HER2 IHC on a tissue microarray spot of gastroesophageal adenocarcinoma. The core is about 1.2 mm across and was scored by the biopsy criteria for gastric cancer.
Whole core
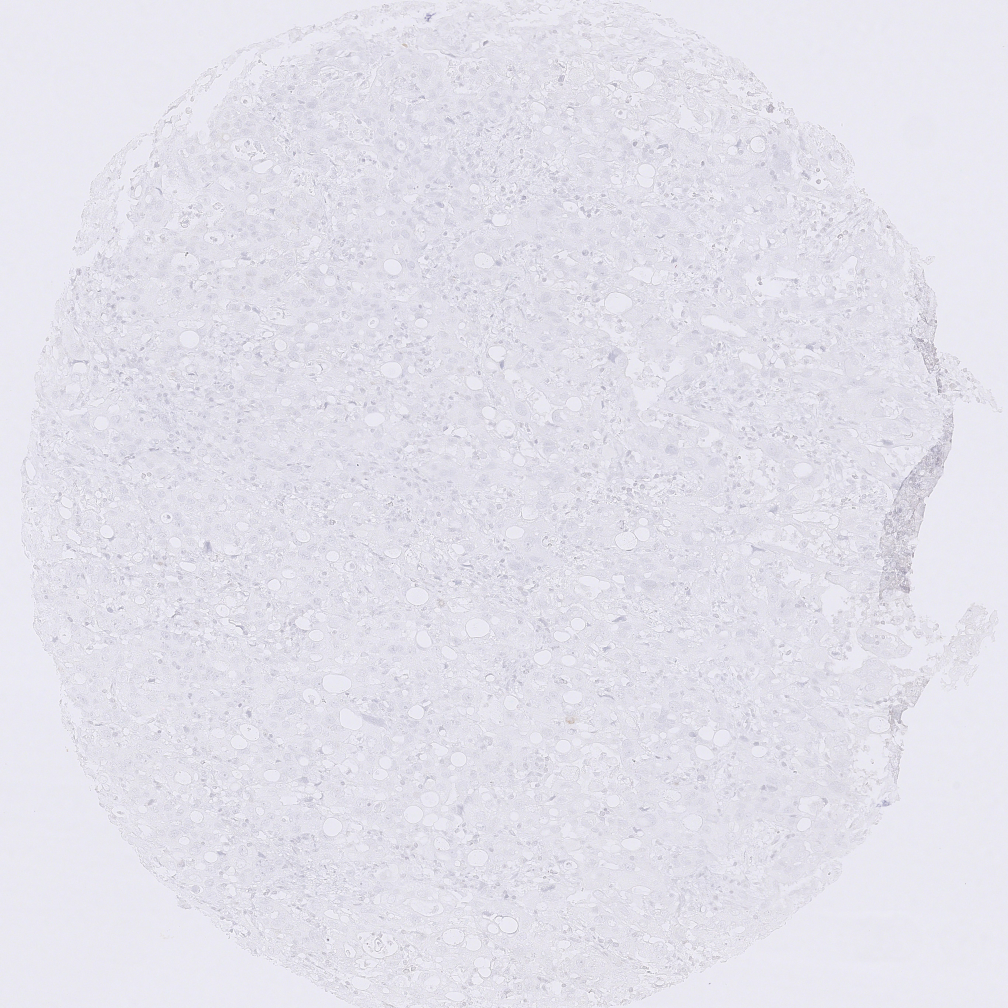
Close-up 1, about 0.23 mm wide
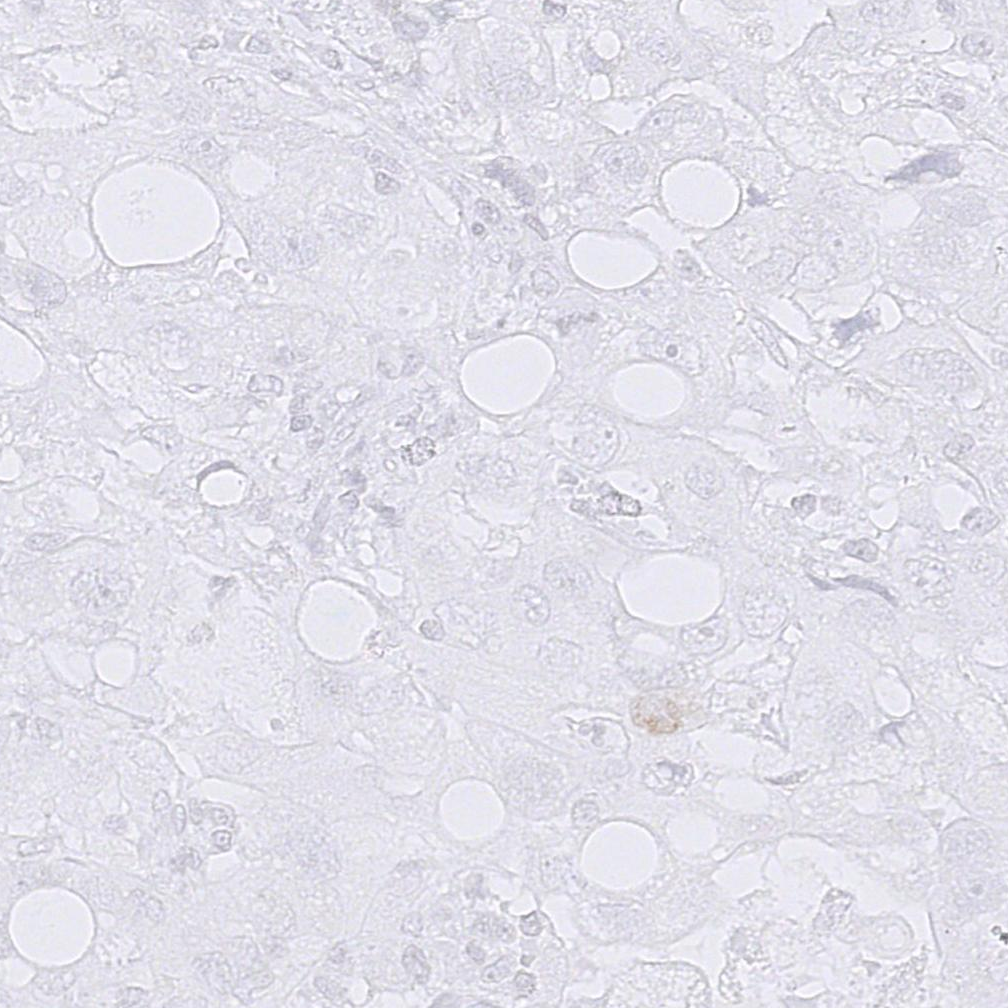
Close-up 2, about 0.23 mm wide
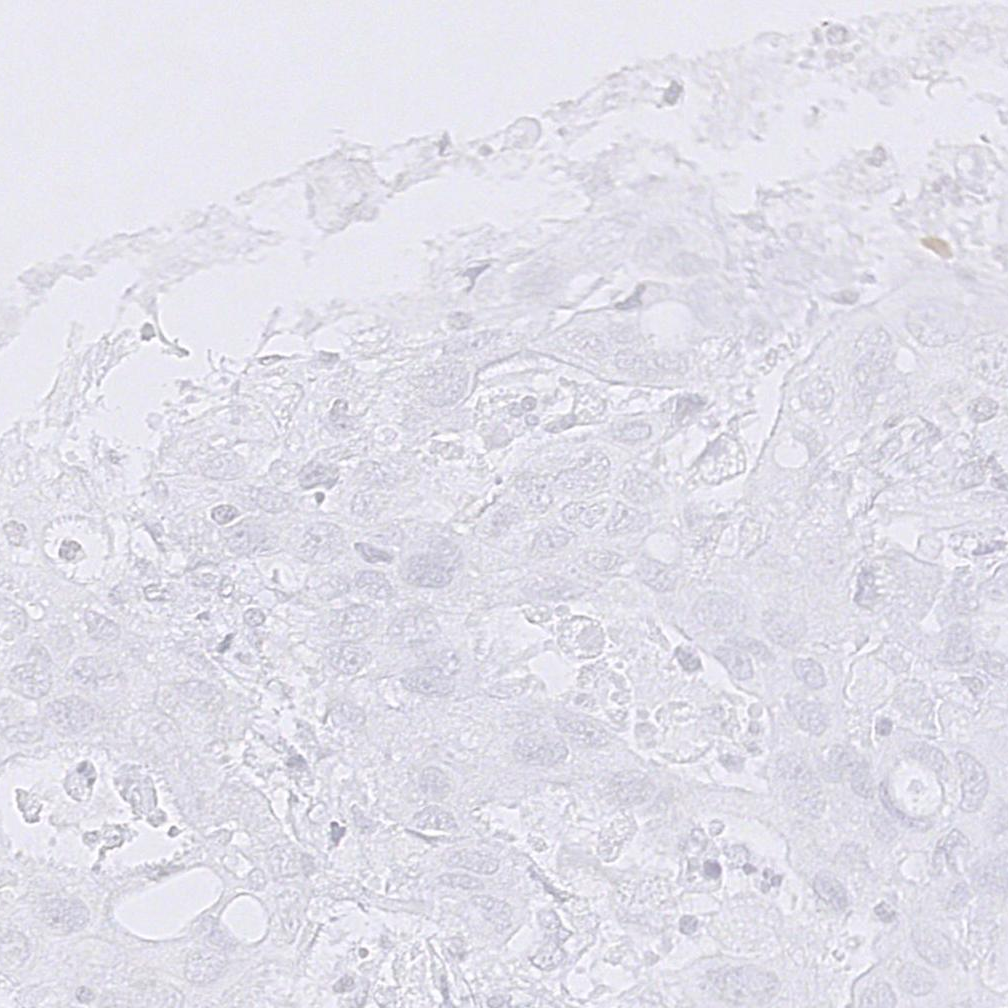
Score 0, which is negative.